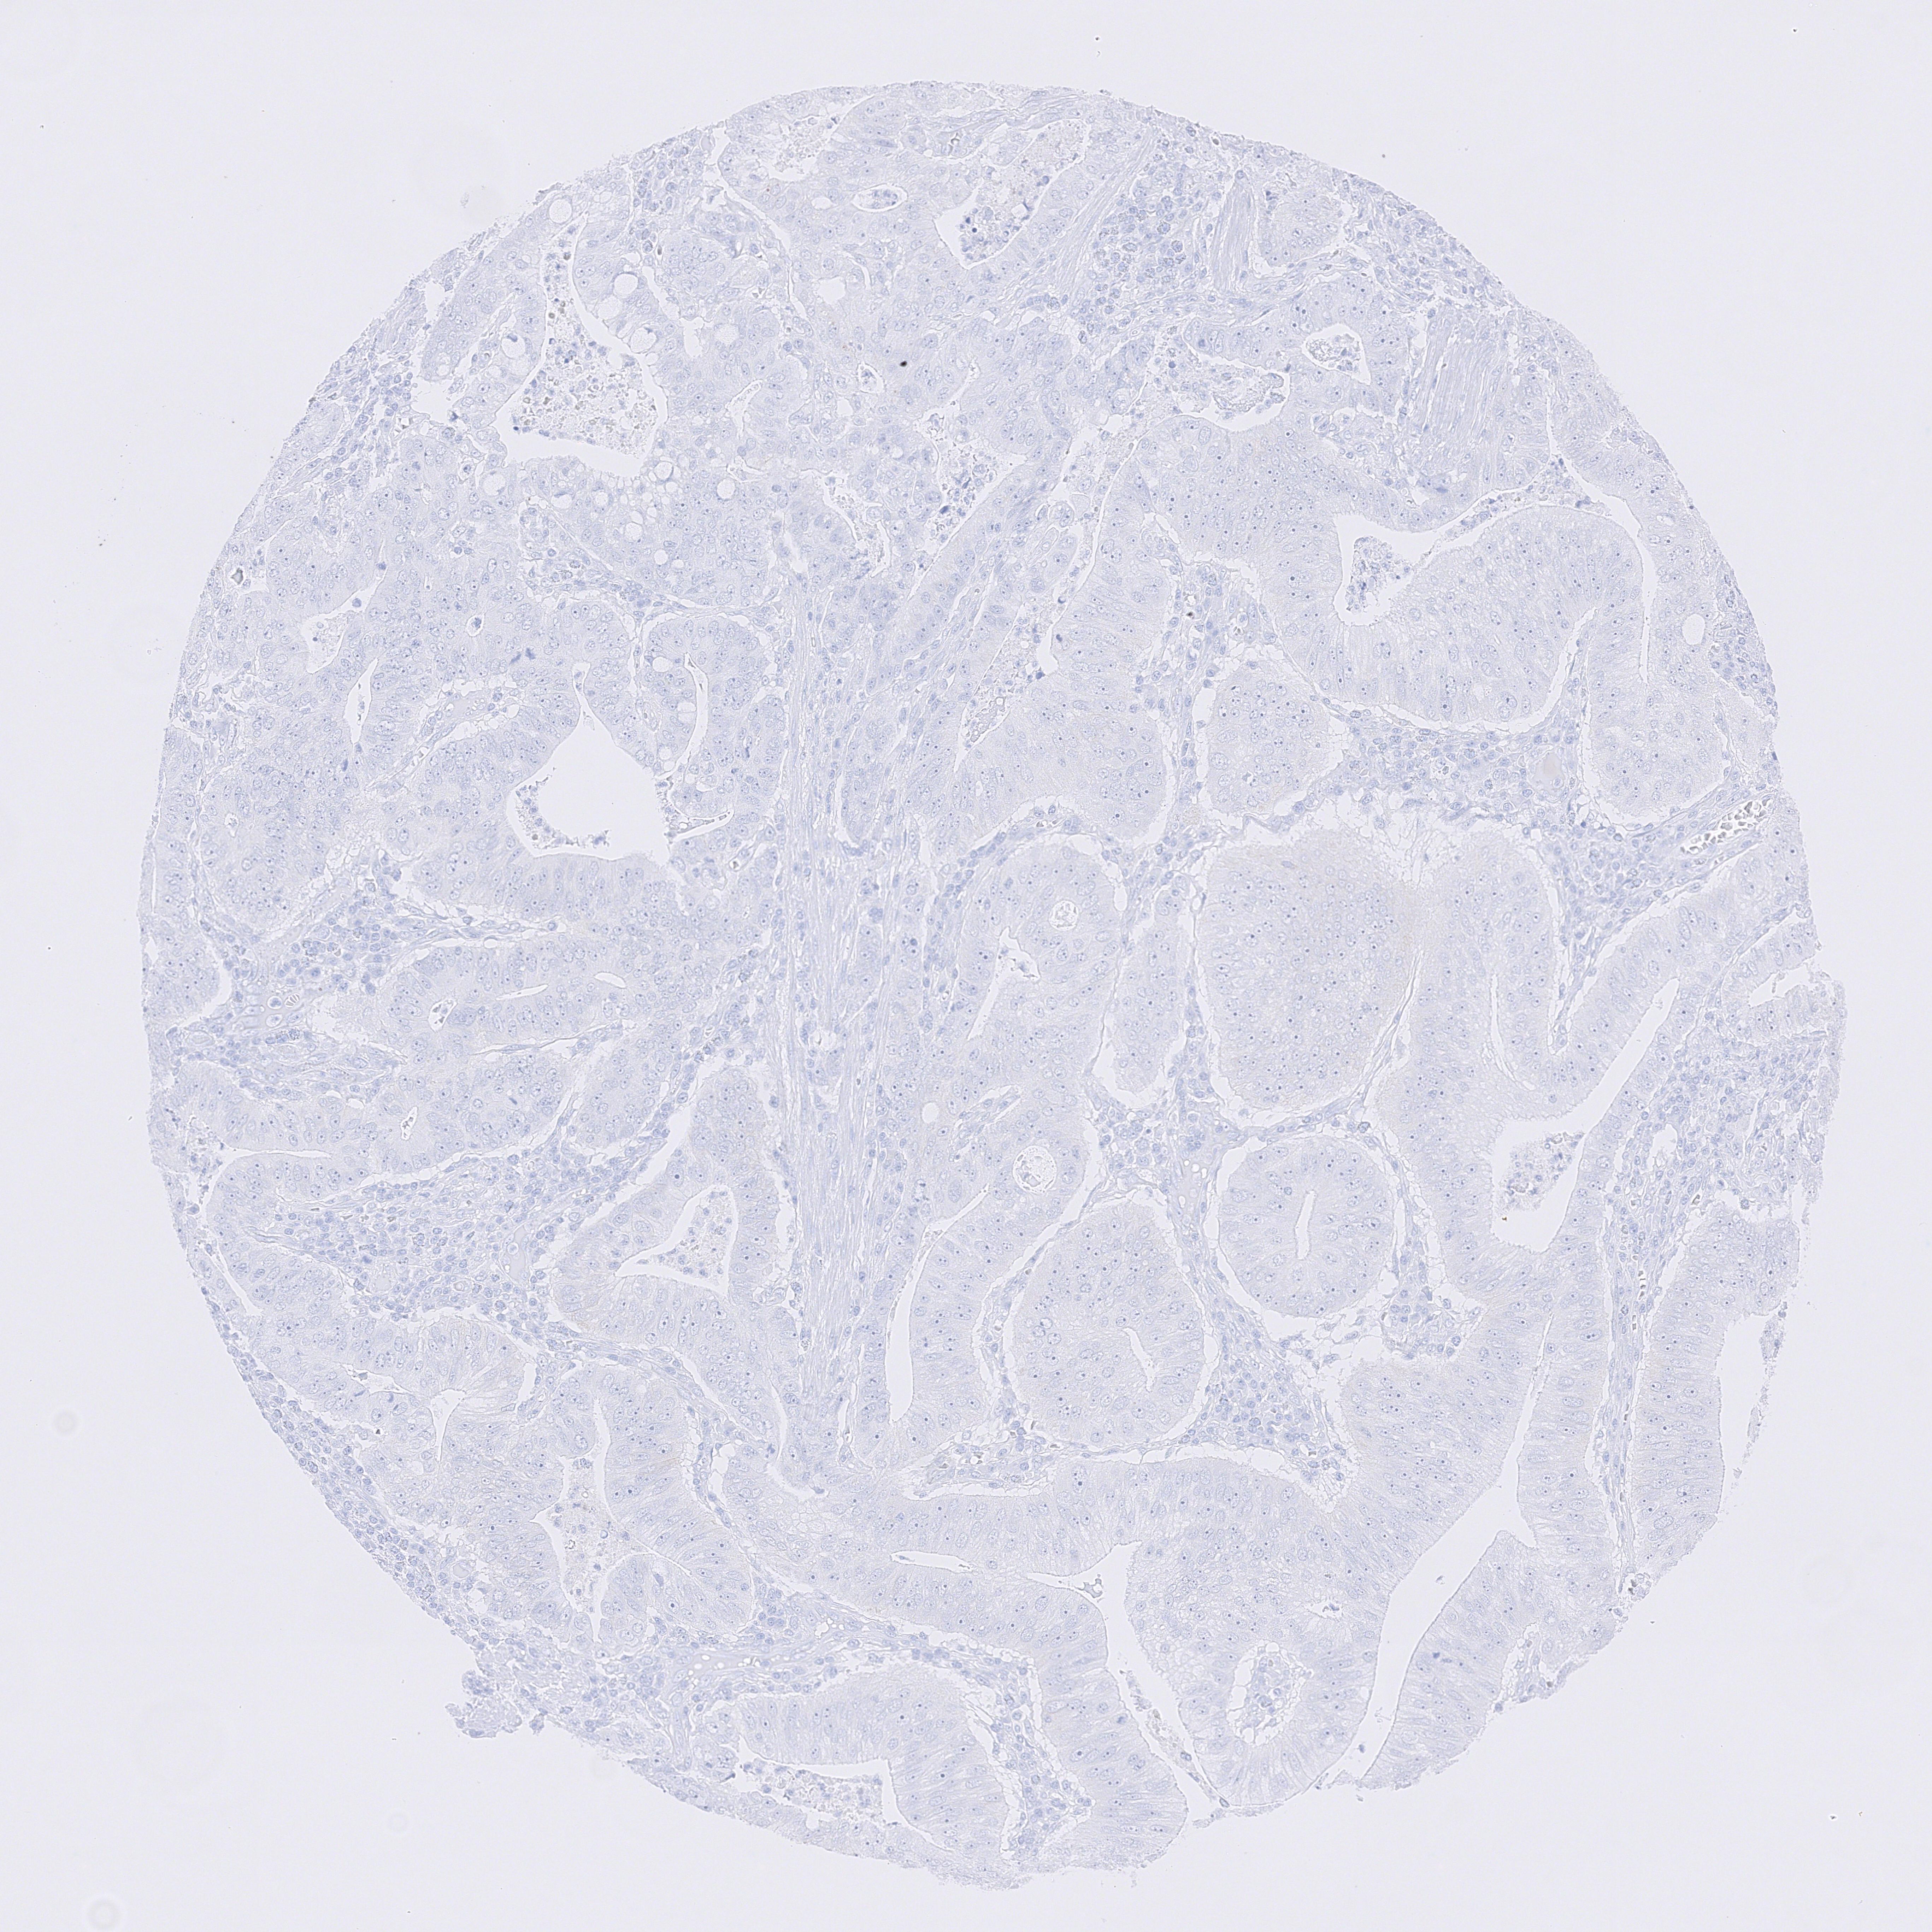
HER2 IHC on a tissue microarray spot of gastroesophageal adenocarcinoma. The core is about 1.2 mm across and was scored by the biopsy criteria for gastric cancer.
IHC score: 0
Interpretation: negative